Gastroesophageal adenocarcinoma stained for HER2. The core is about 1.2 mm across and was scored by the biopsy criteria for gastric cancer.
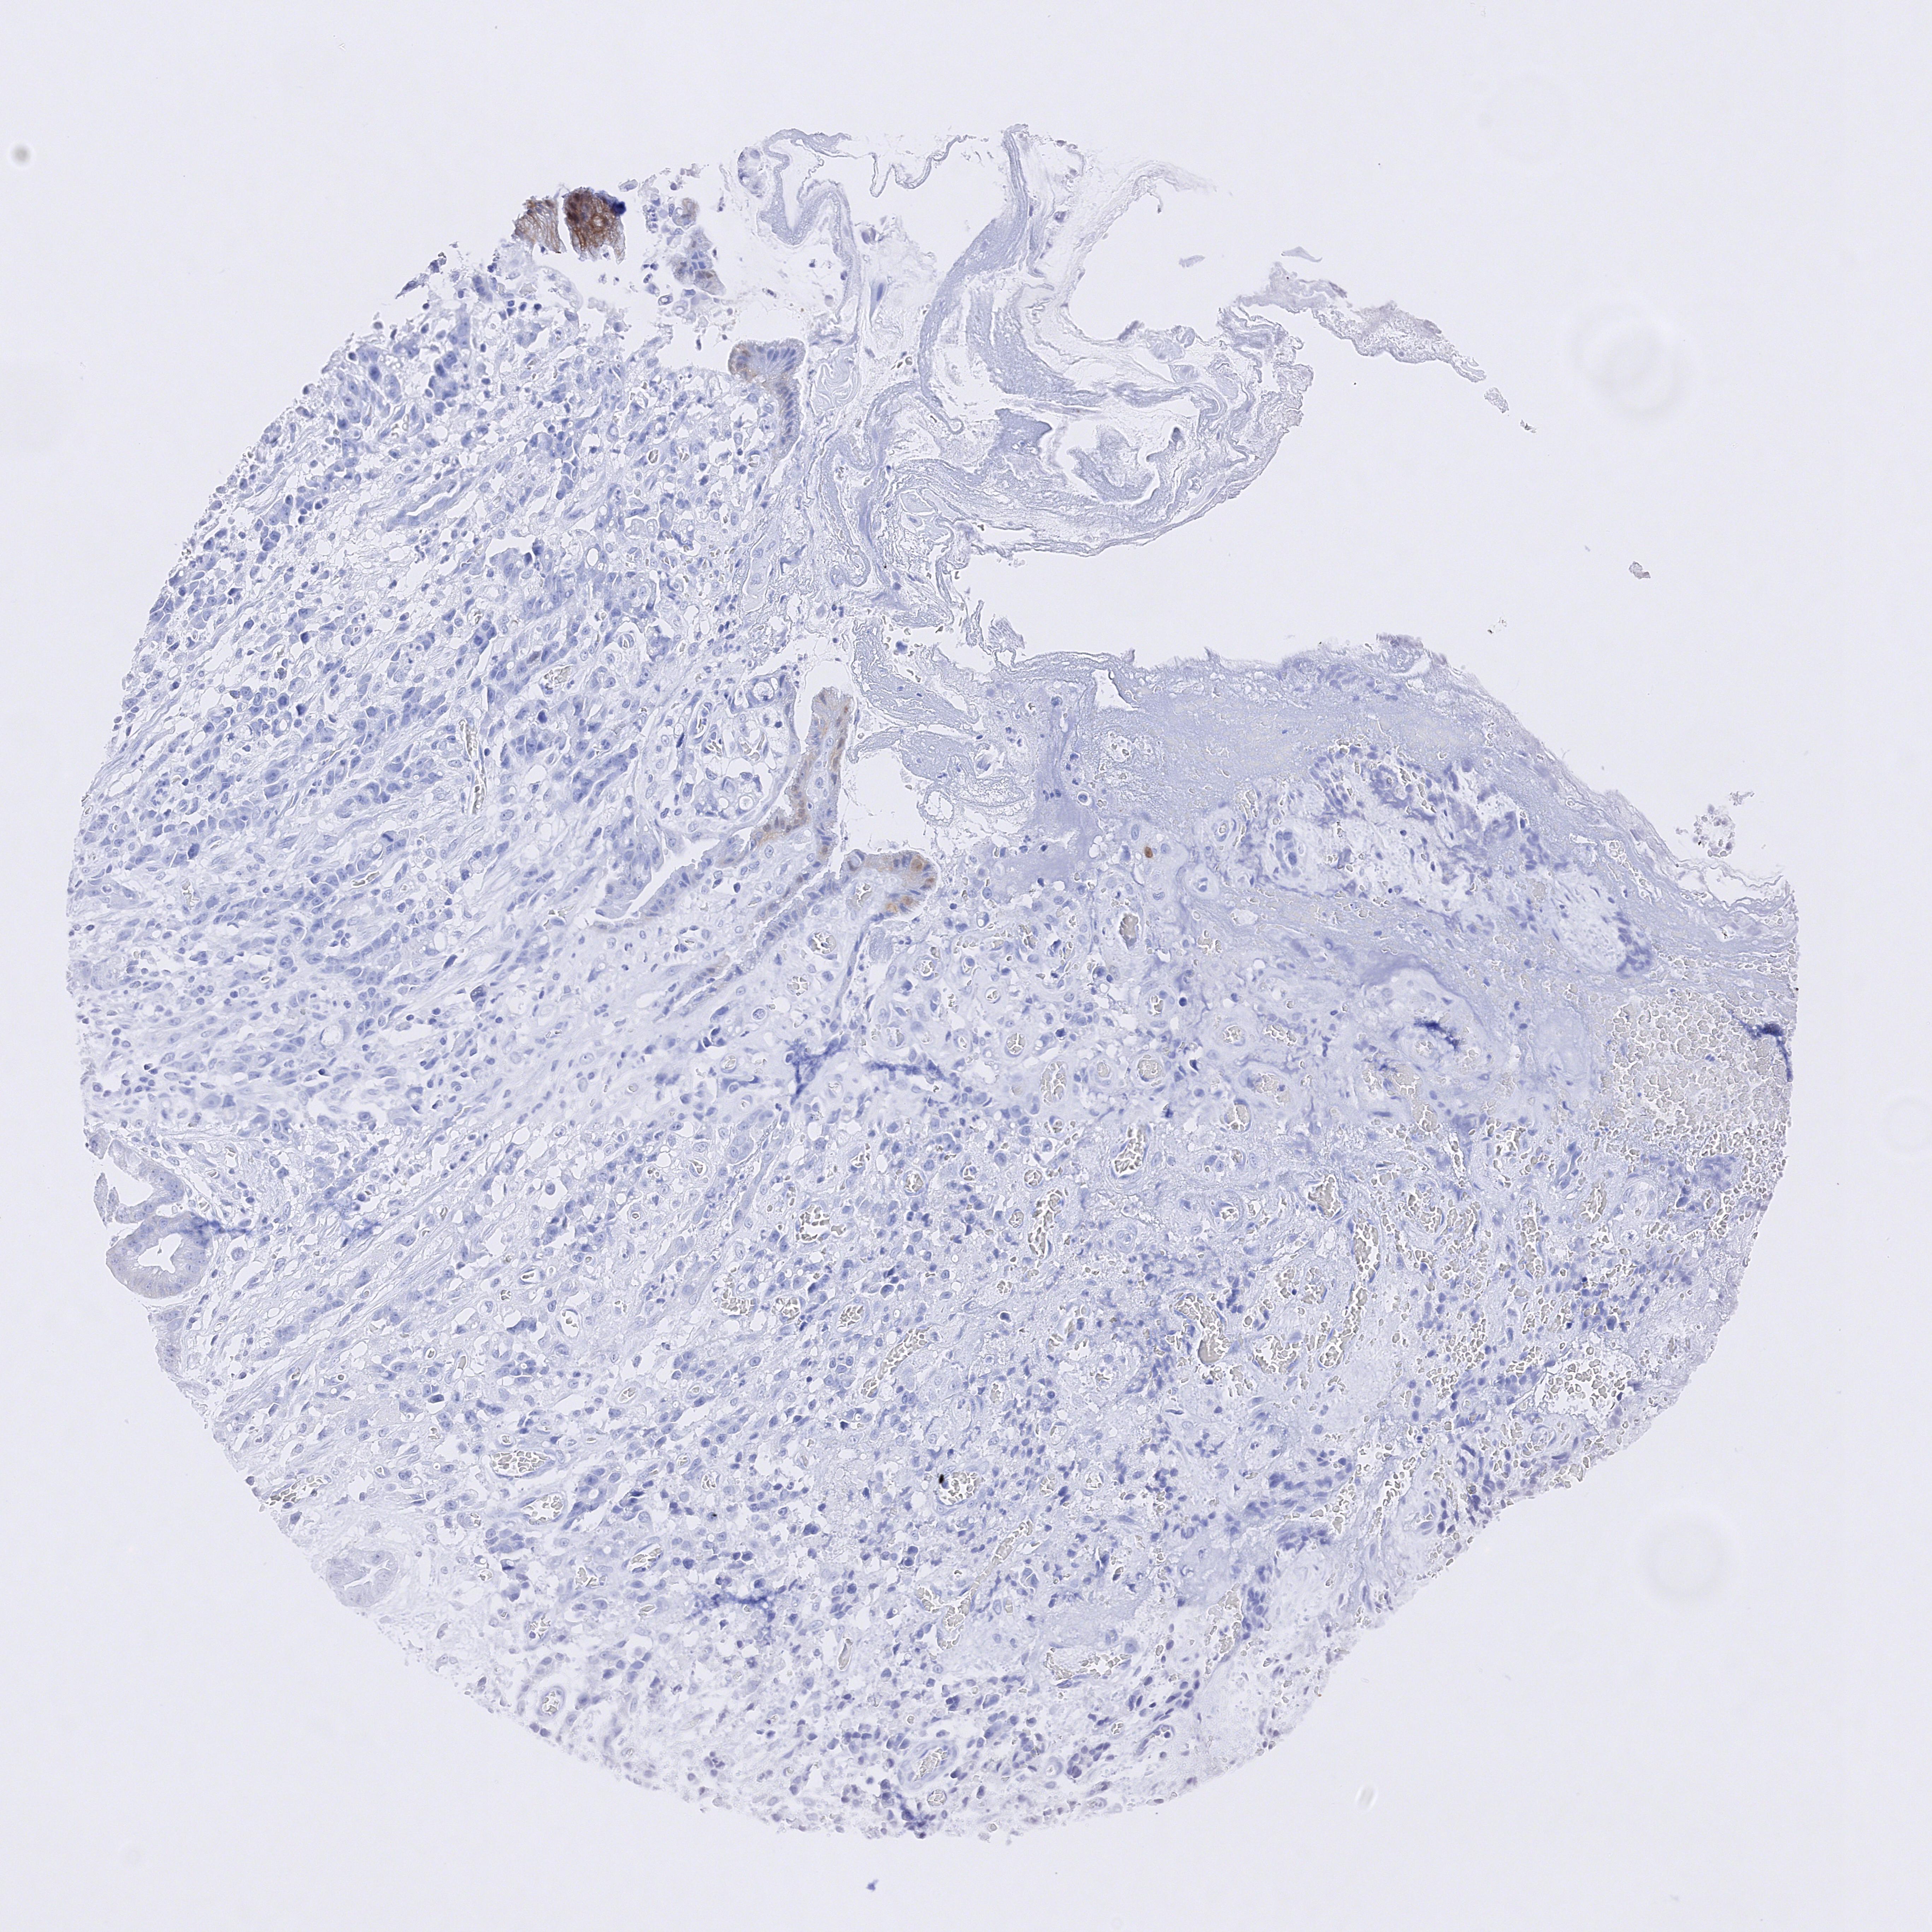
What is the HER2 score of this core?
Score 0, which is negative.